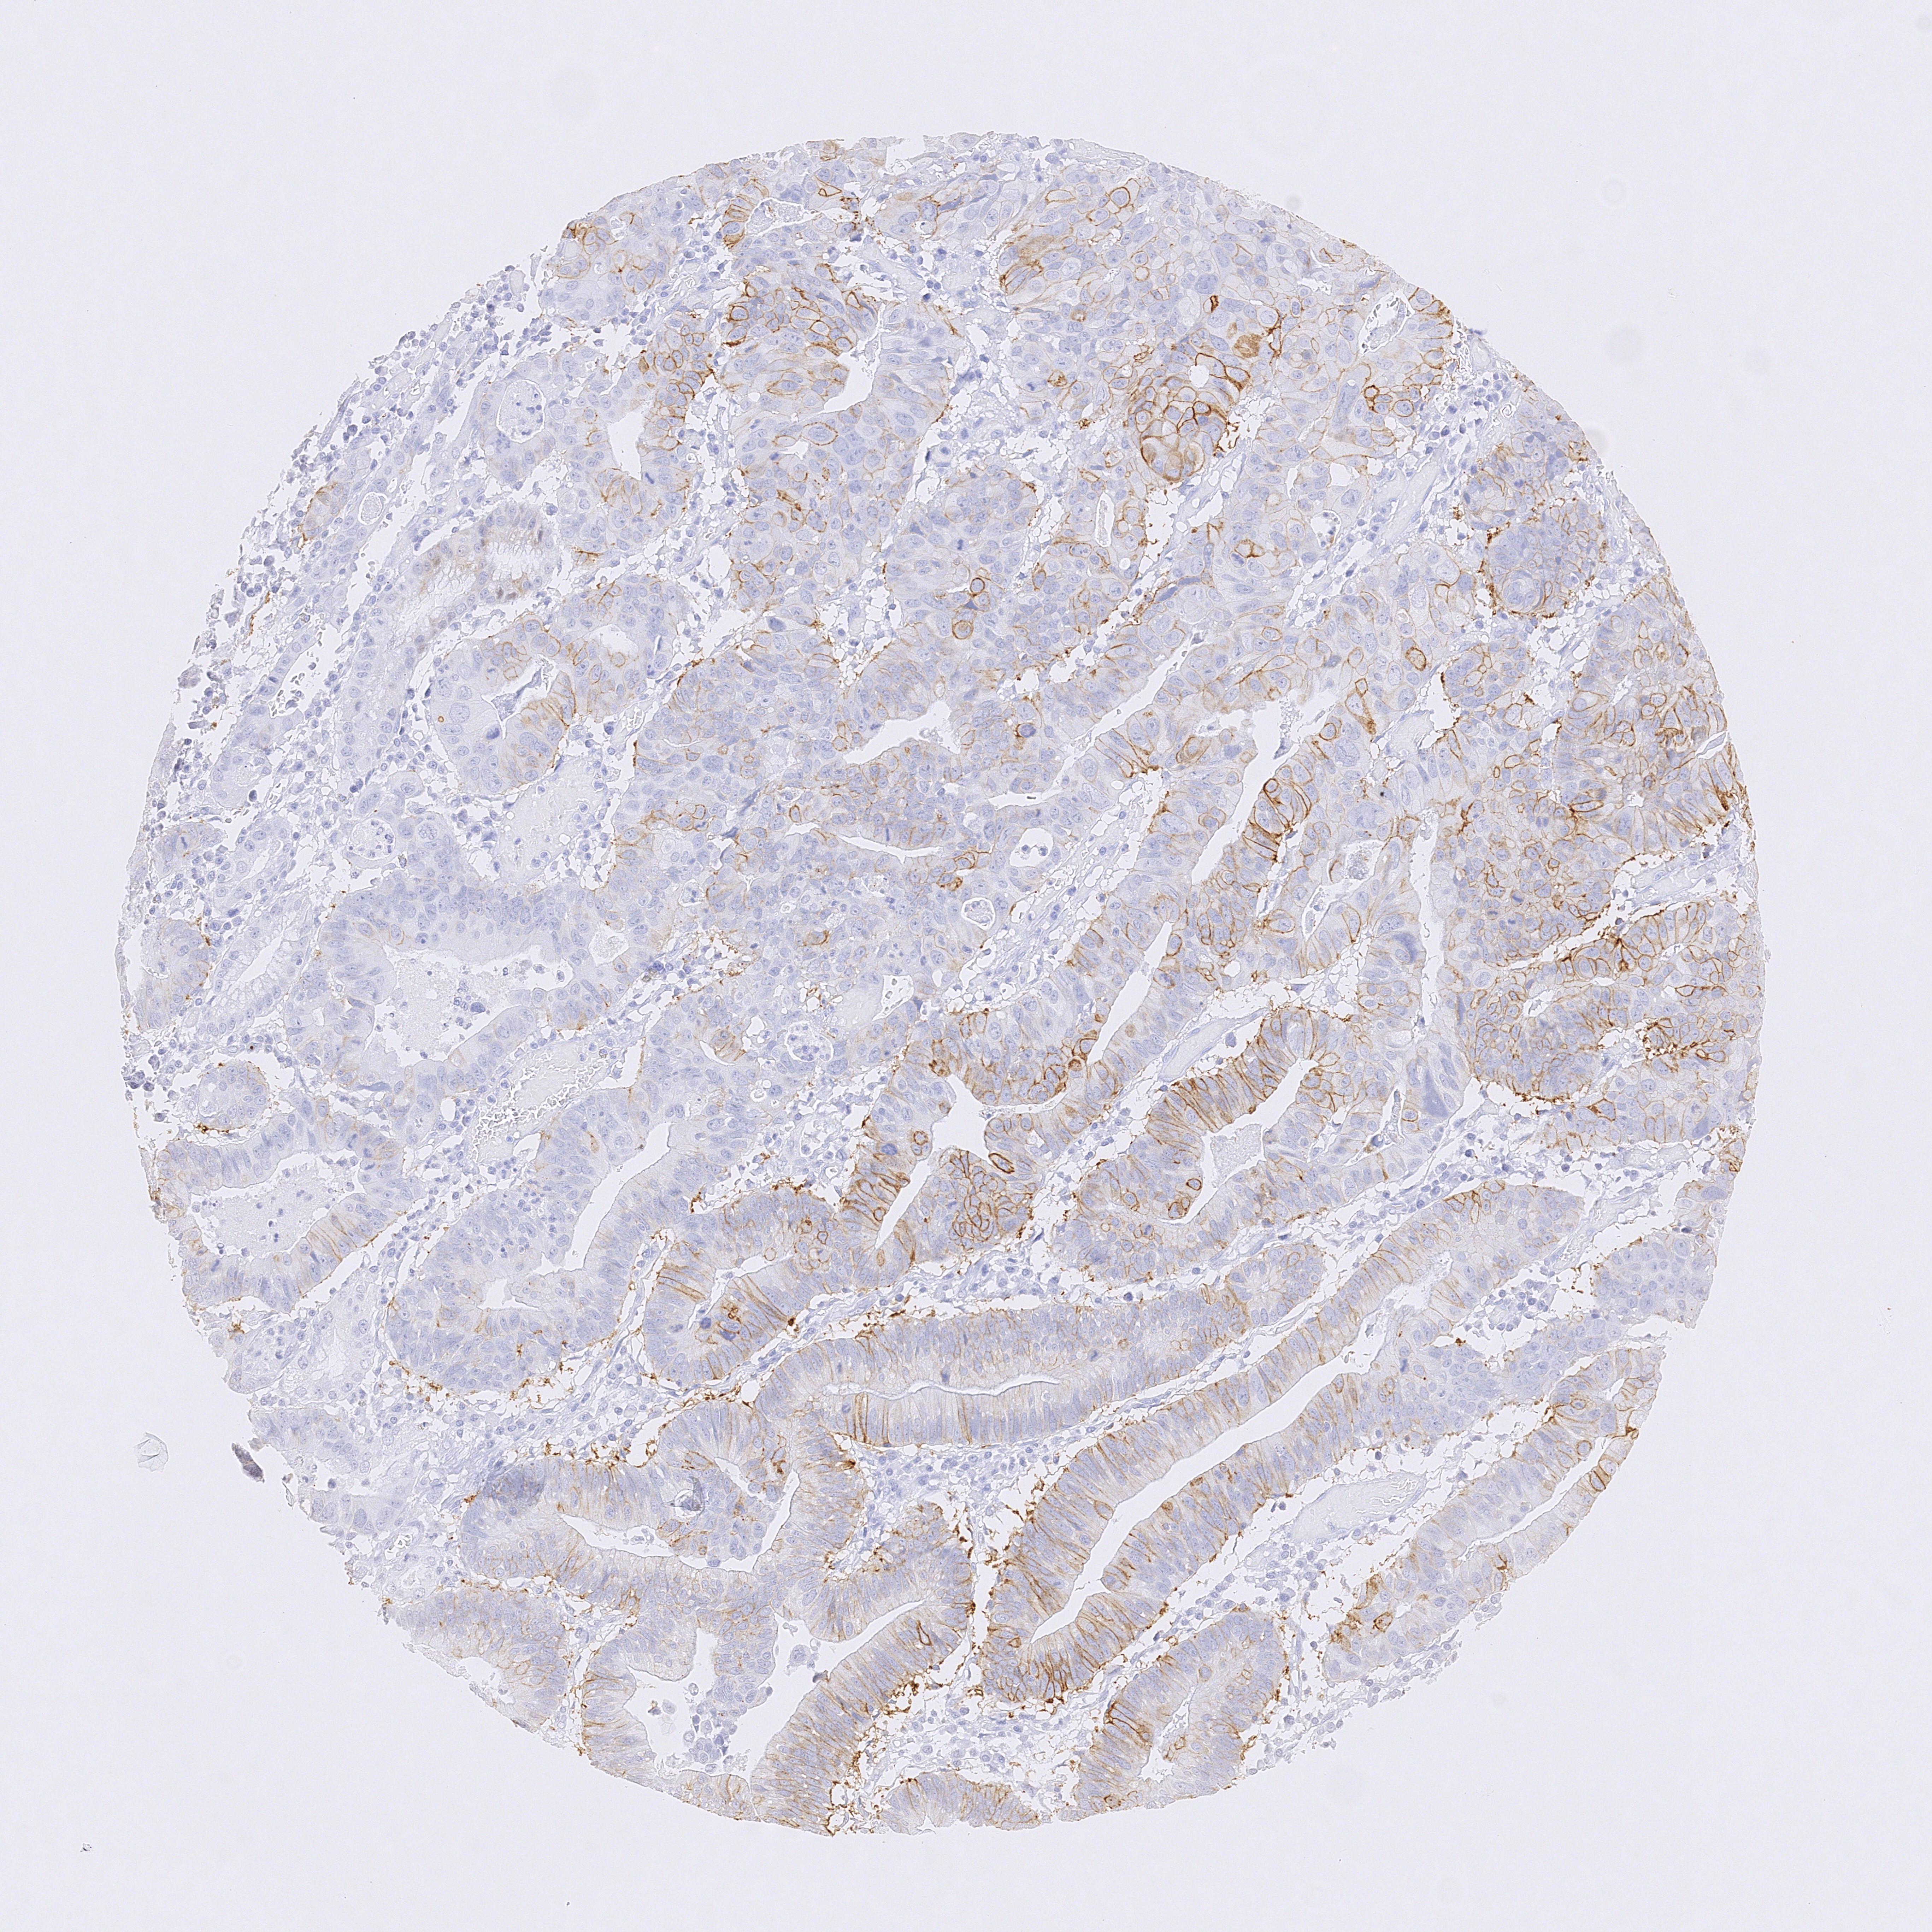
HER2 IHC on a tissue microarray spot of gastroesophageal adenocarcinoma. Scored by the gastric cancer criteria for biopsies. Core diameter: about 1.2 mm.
{"her2_score": "2+", "interpretation": "equivocal"}
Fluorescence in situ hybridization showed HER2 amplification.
Final HER2 status: positive.